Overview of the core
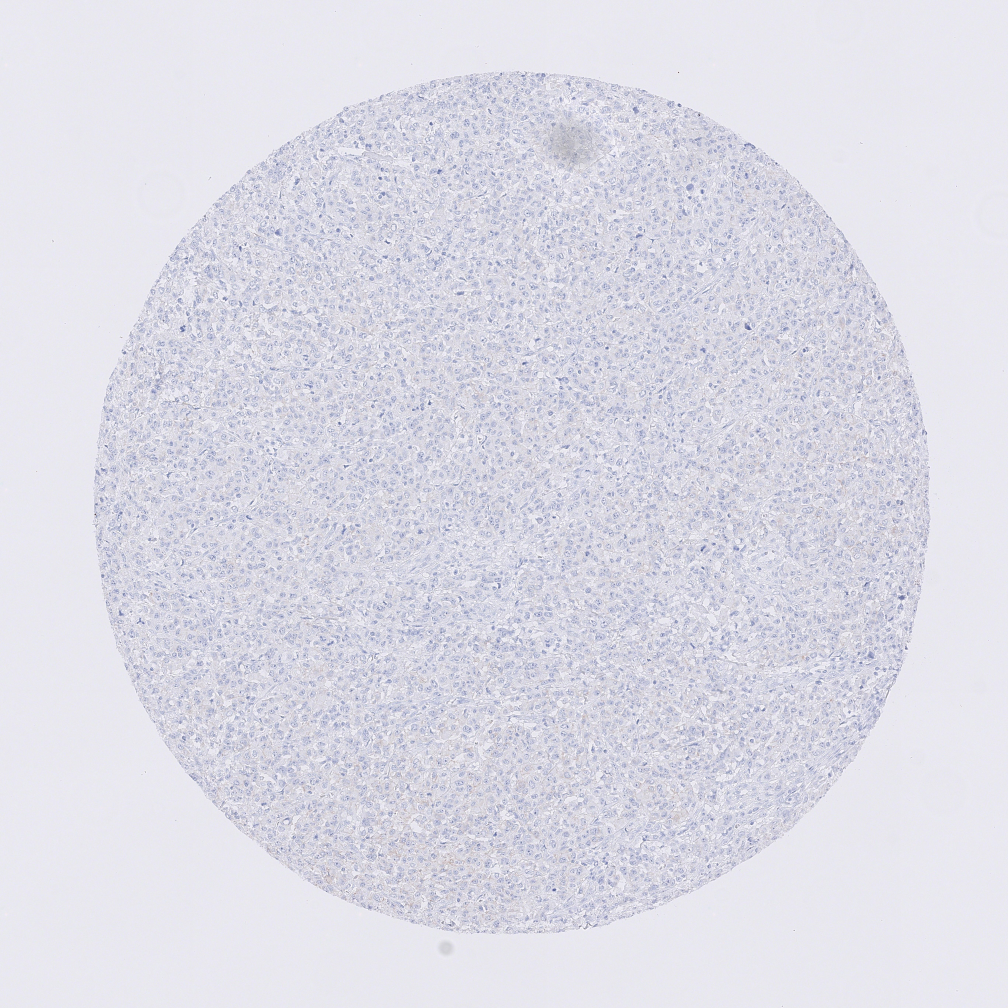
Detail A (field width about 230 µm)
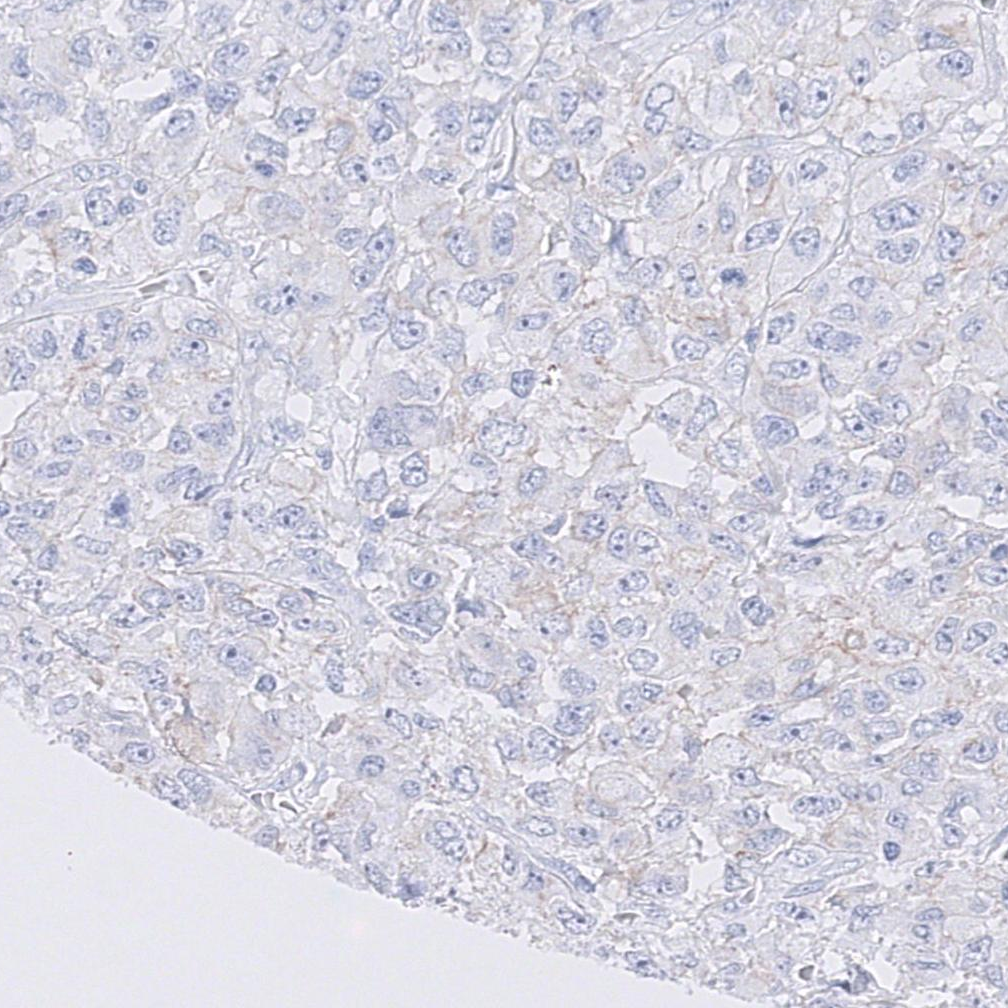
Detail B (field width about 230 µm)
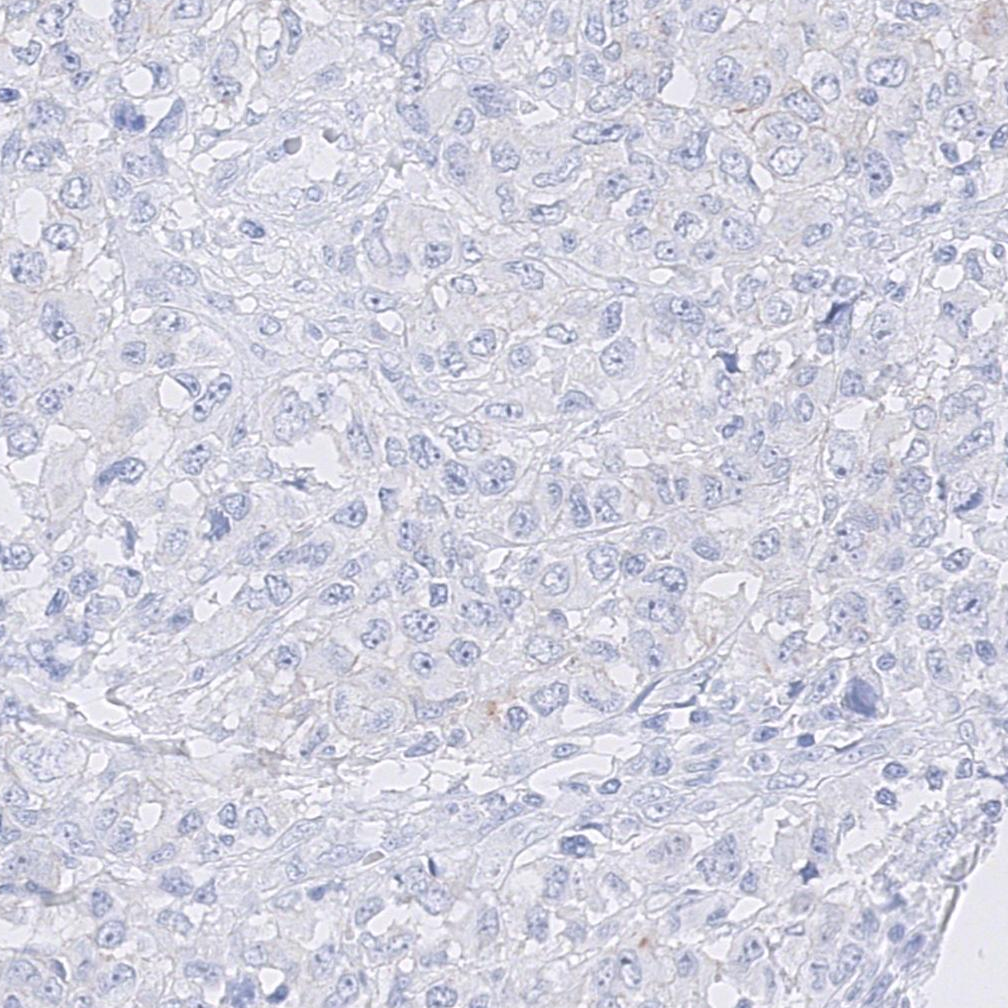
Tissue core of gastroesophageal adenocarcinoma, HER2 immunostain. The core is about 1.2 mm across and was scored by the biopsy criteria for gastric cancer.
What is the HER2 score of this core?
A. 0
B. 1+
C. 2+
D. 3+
A. 0